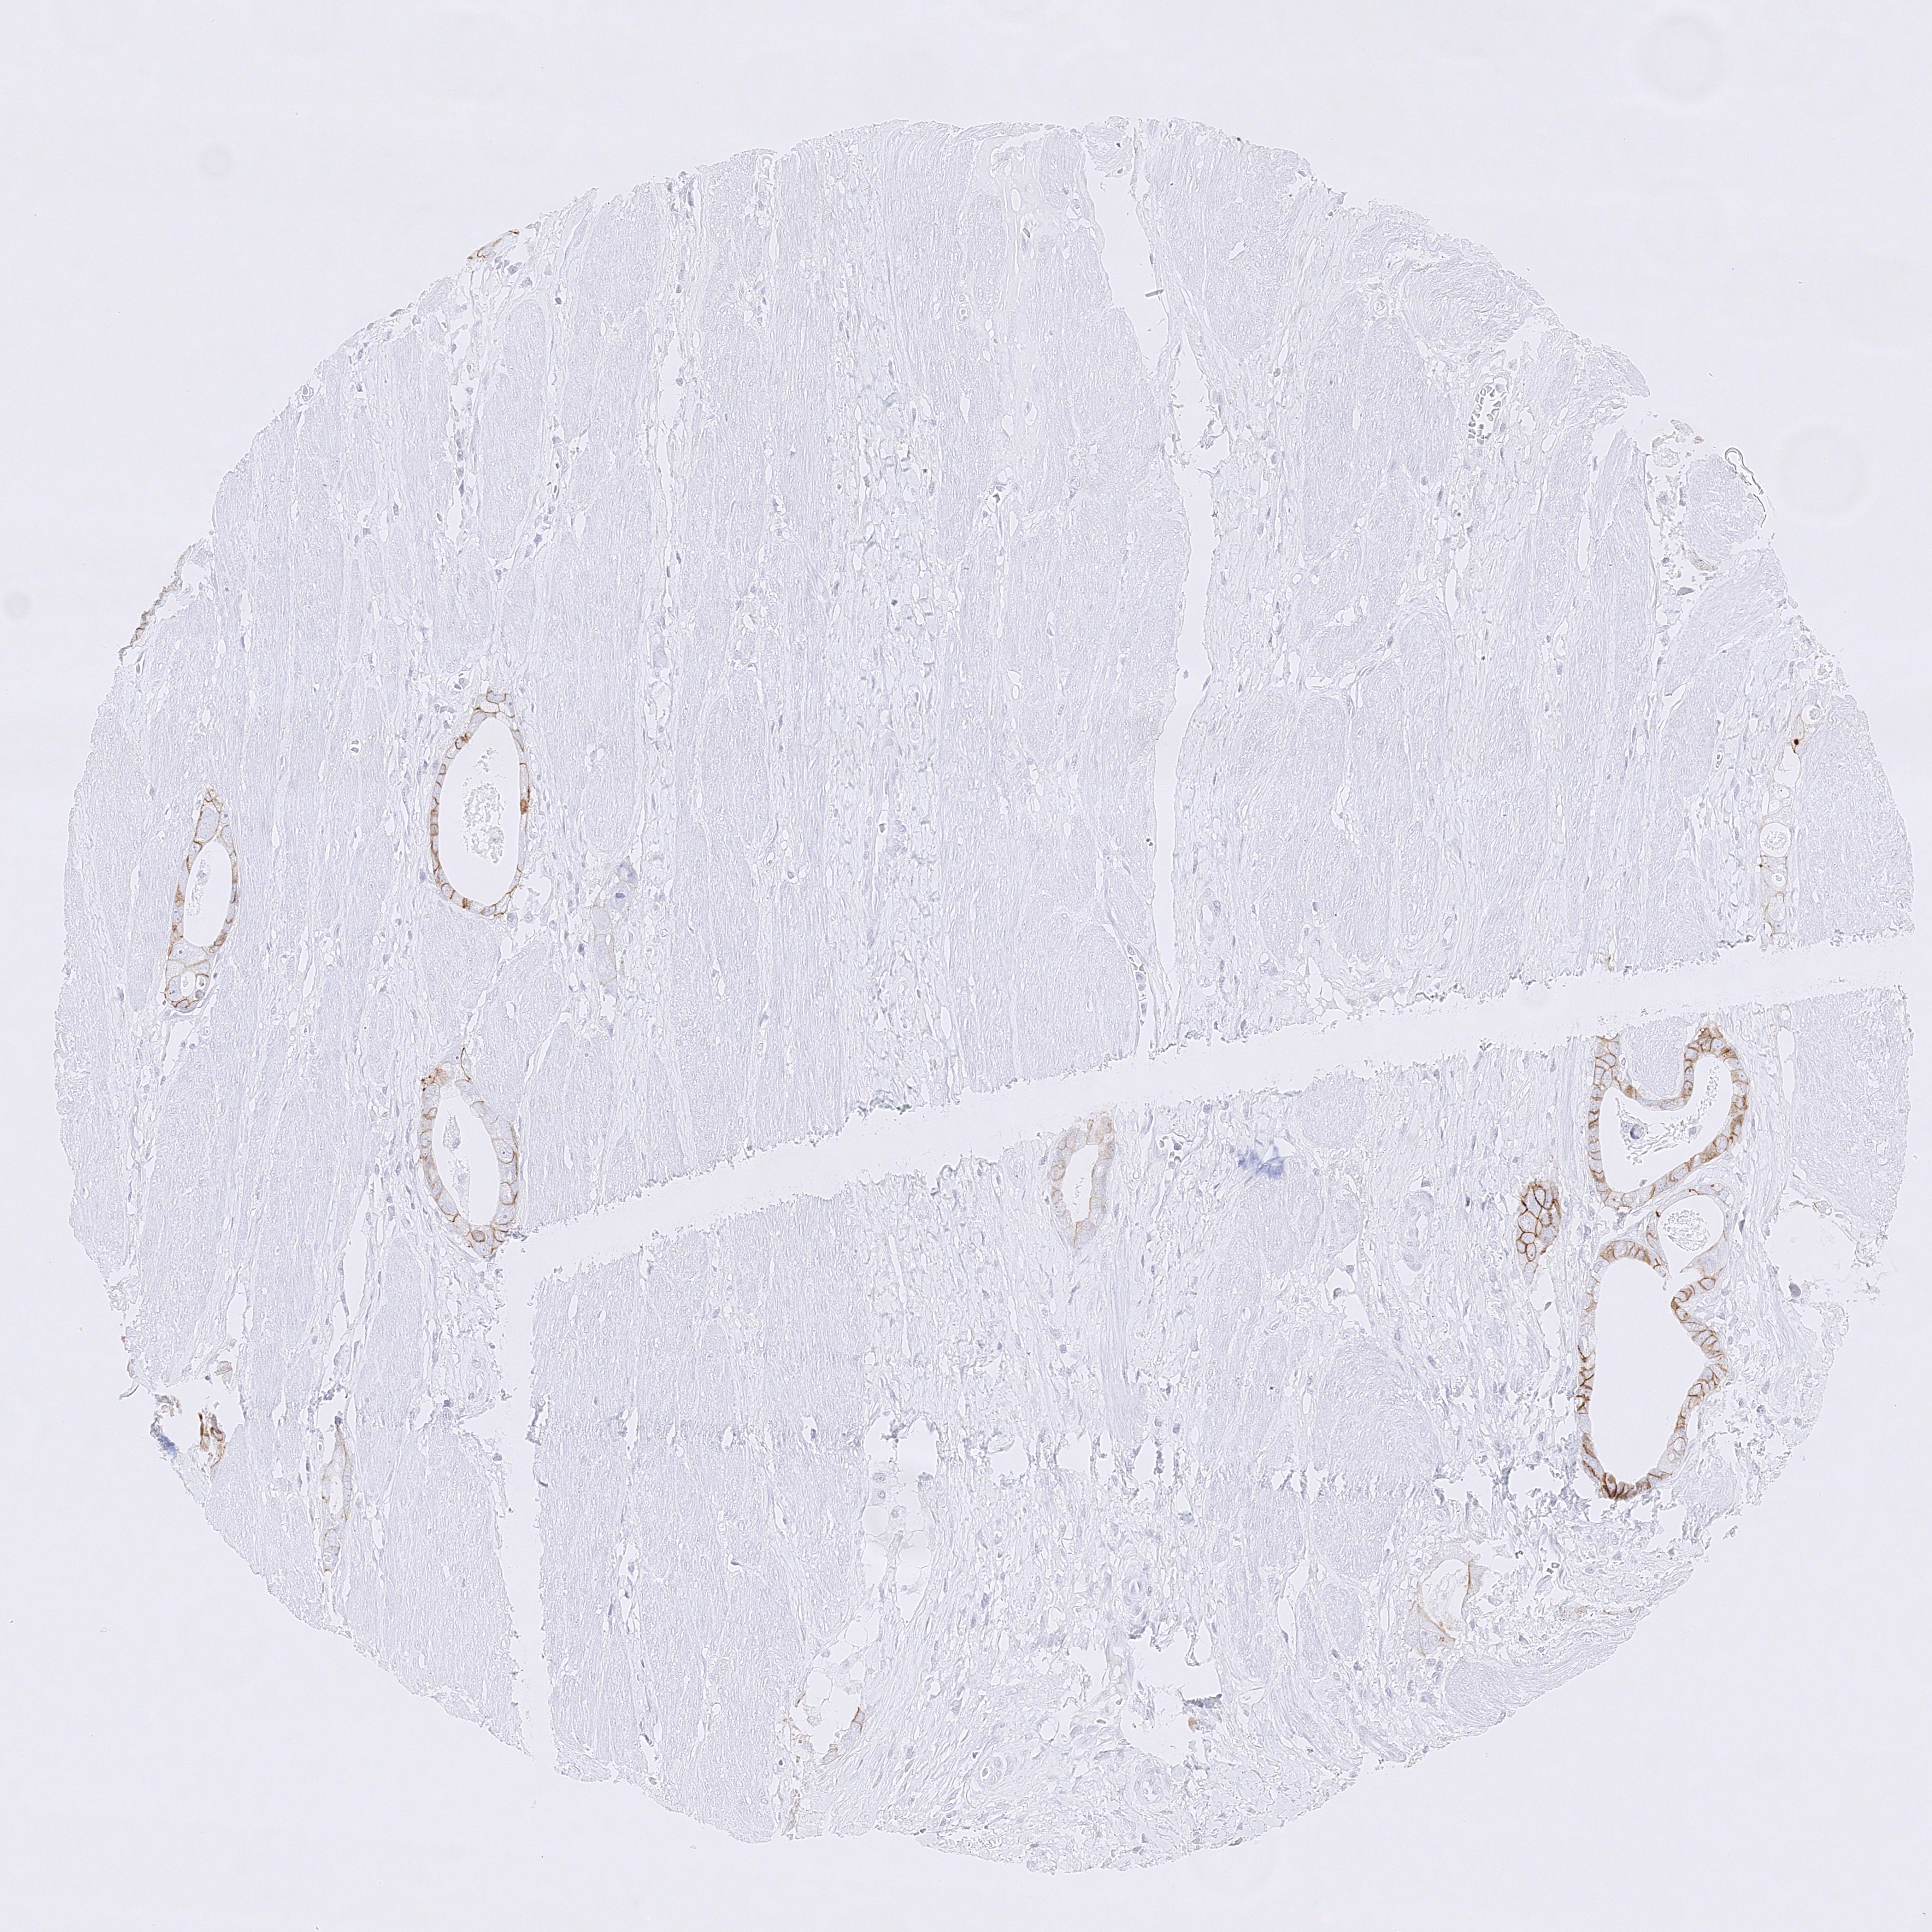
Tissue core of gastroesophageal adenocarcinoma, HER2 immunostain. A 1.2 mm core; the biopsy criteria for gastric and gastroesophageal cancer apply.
Score 2+, which is equivocal.
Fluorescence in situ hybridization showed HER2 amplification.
The final HER2 status is positive.